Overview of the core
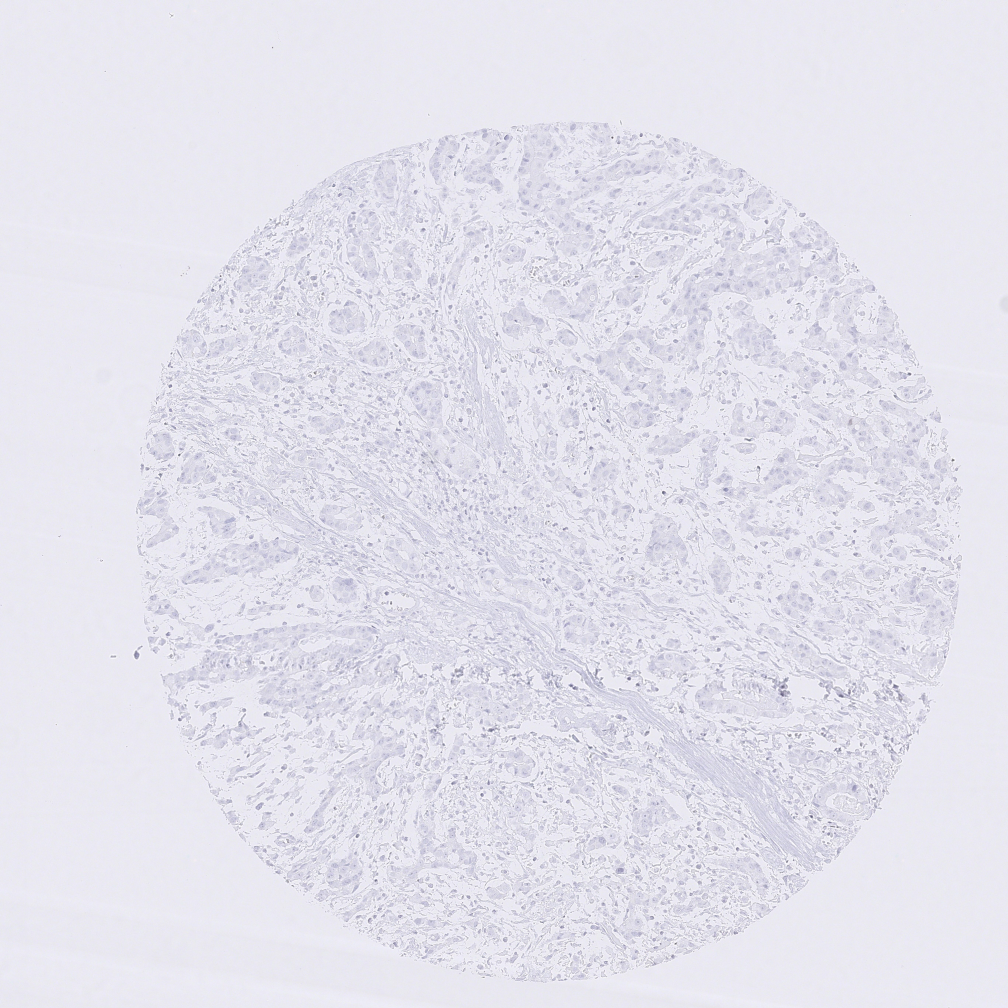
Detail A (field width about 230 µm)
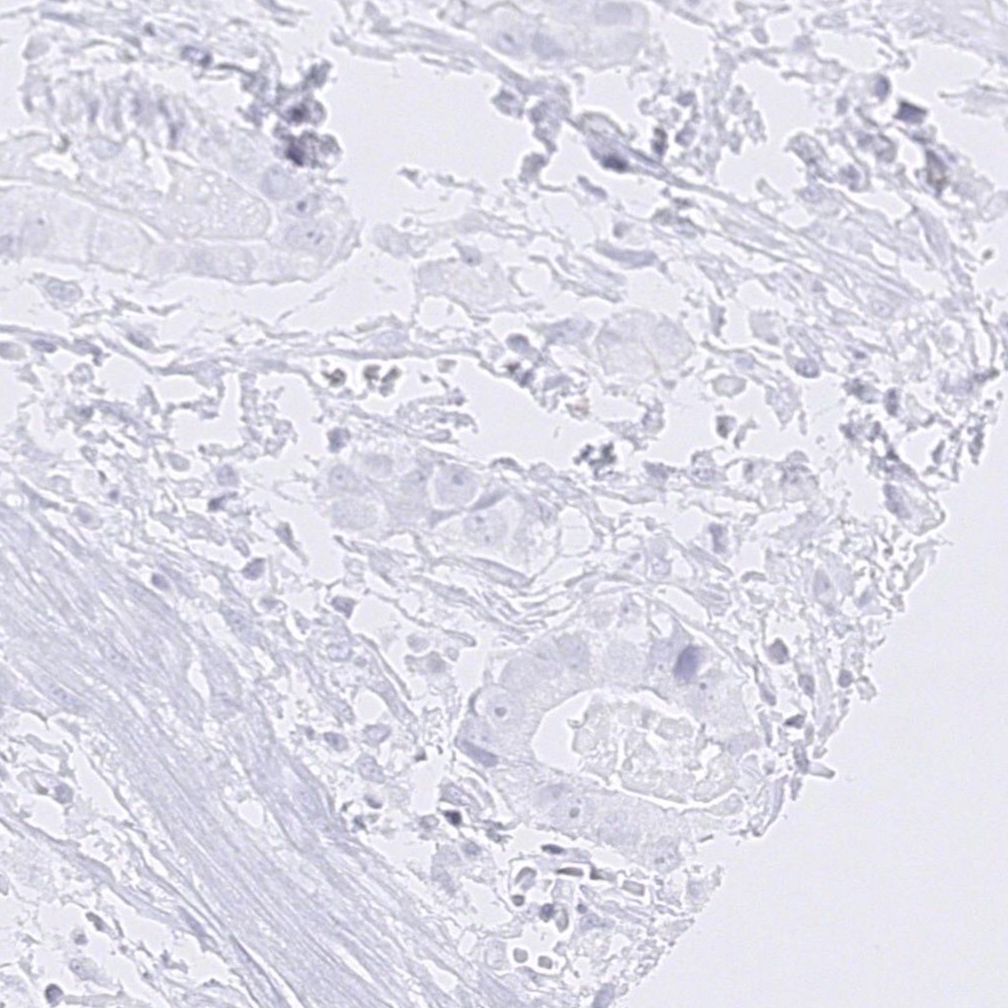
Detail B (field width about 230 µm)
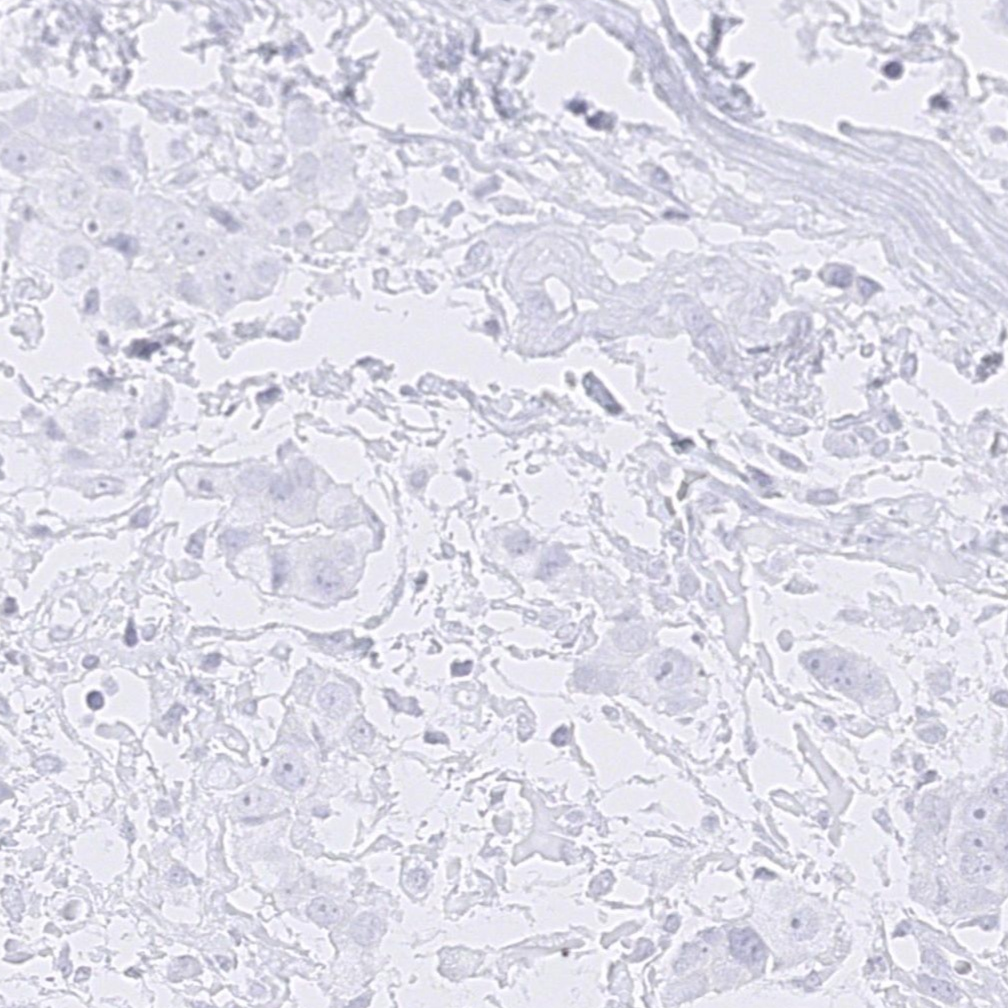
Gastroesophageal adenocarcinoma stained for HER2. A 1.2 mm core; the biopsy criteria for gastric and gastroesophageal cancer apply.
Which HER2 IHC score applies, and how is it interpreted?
HER2 score 0, negative.